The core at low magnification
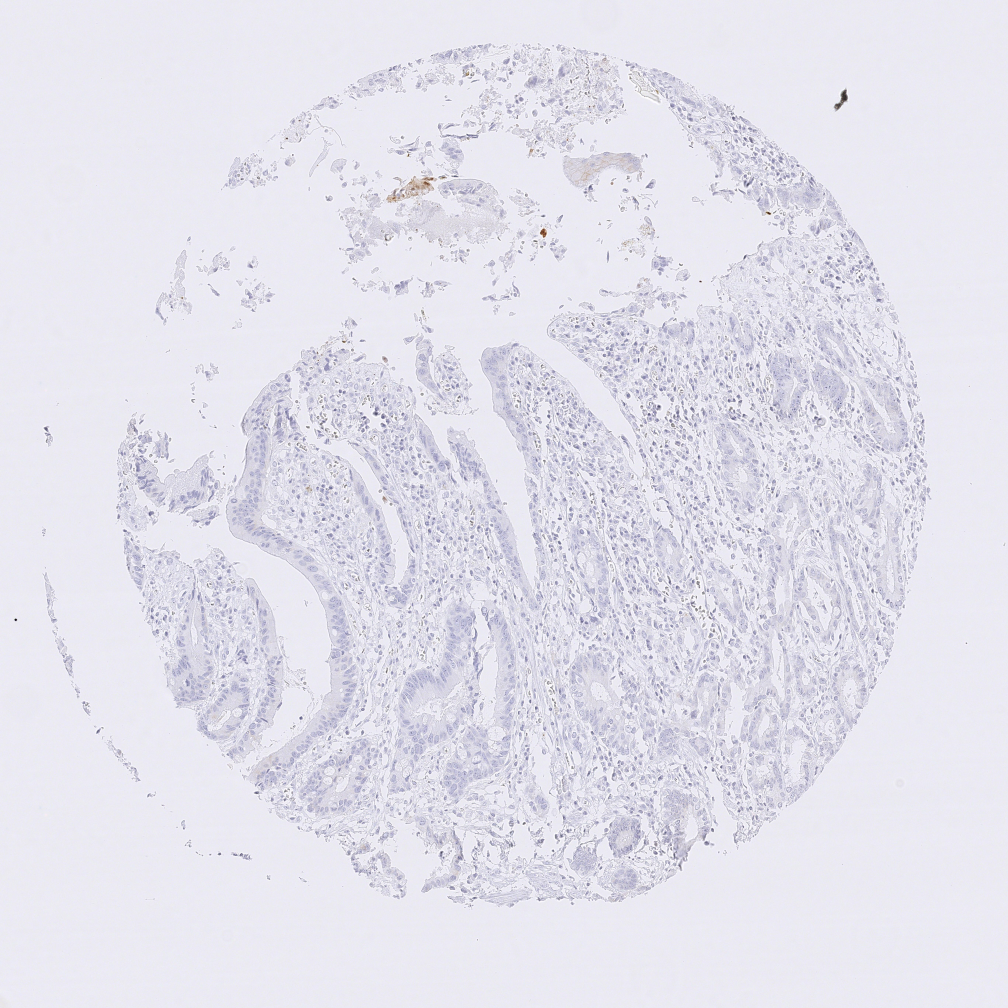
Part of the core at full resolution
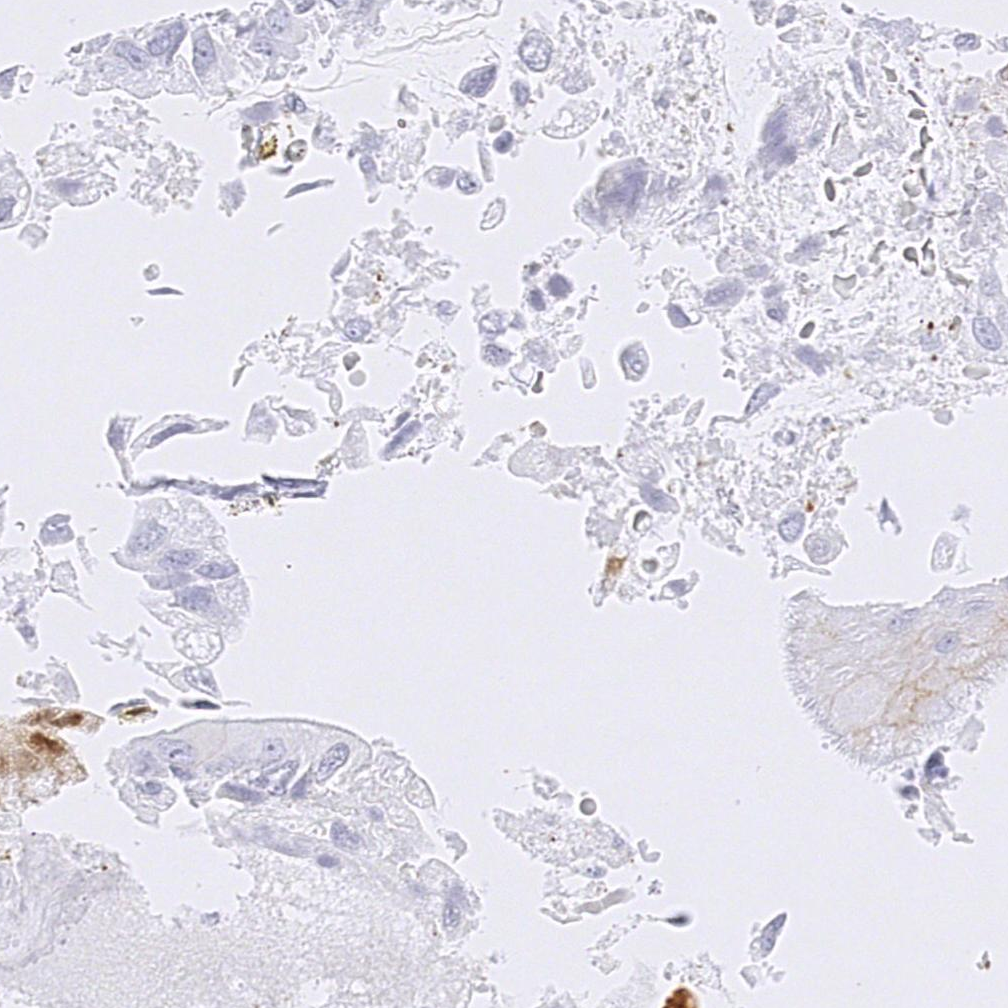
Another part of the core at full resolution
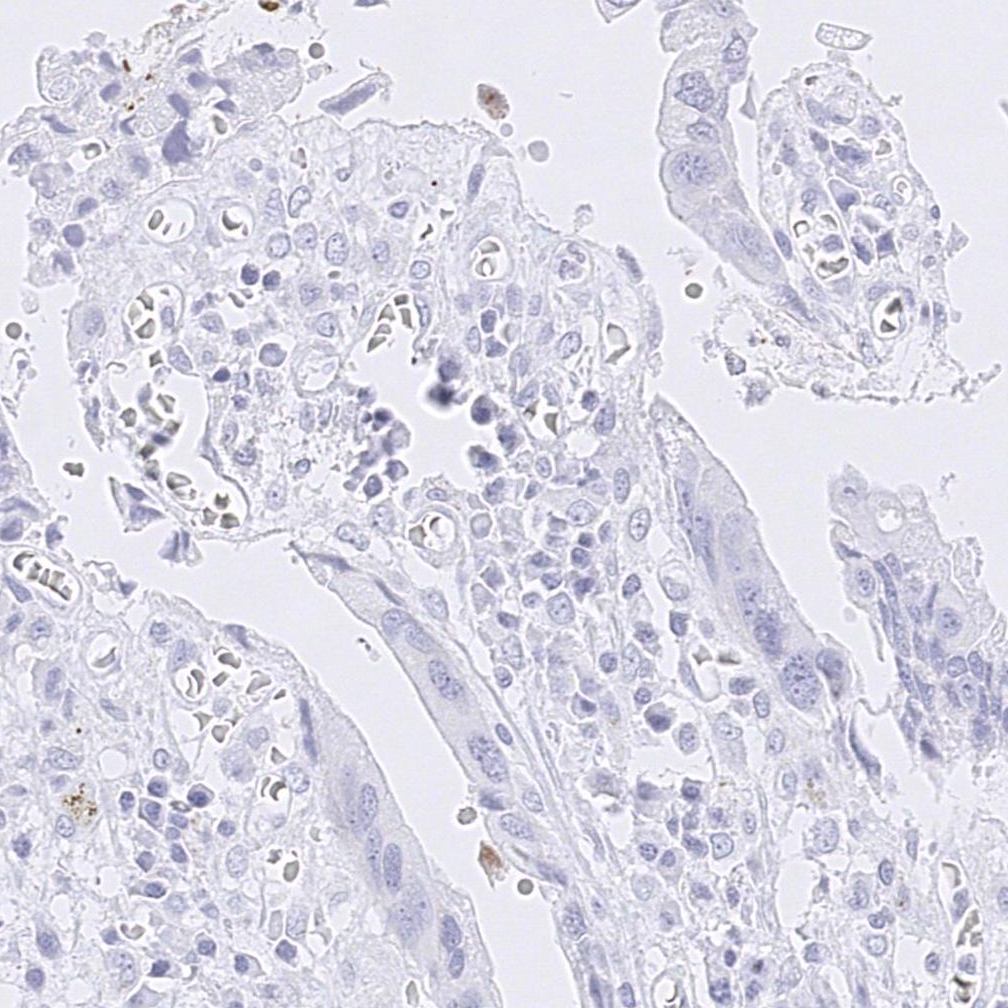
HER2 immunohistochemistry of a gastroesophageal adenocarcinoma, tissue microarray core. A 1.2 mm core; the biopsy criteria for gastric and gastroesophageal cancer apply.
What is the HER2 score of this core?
HER2 IHC score 0, negative.